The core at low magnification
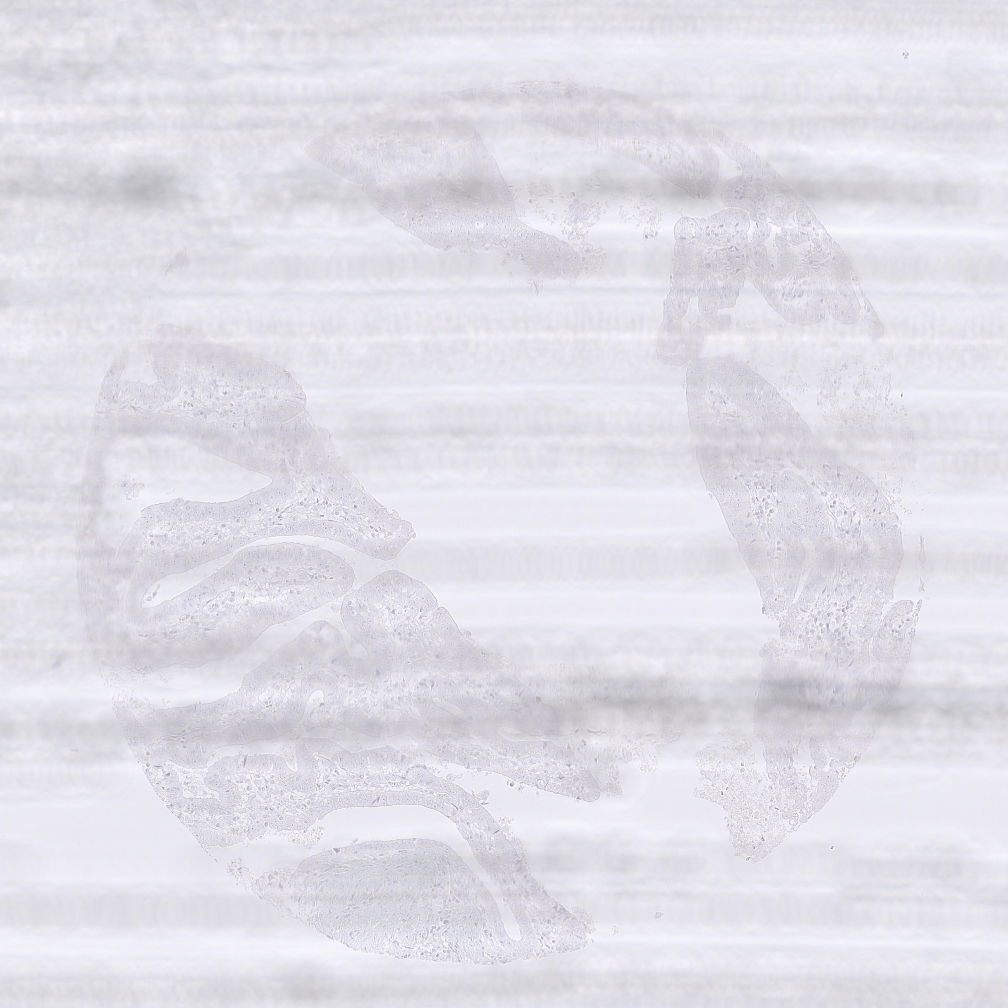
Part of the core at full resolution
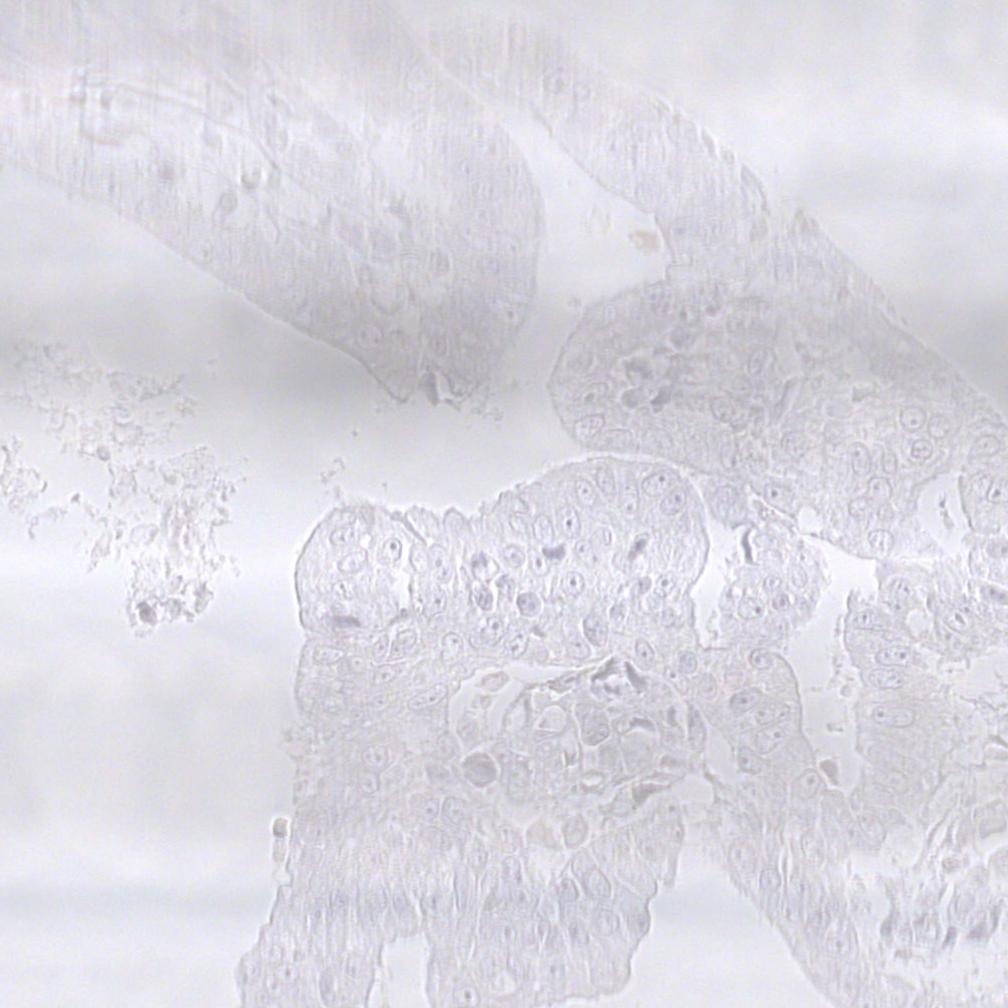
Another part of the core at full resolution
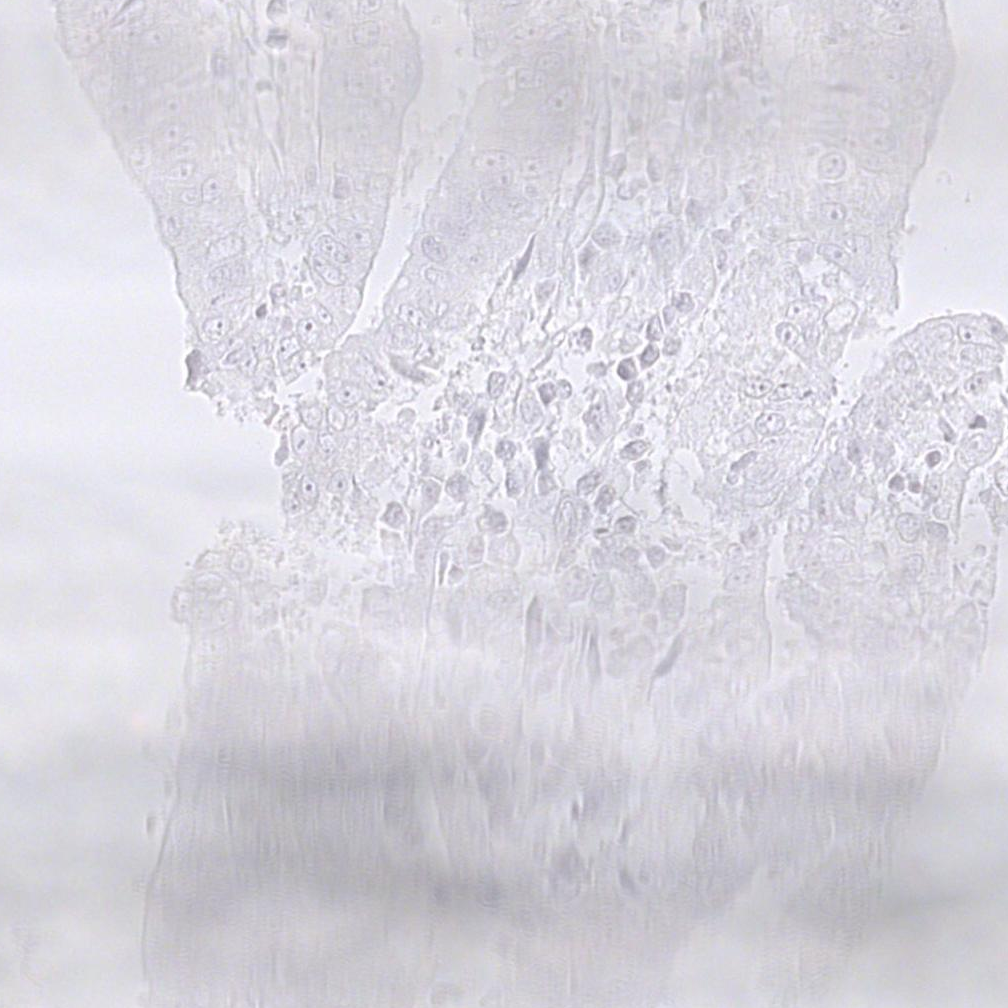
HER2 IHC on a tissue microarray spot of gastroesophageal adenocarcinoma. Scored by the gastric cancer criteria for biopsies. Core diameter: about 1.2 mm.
Score 0, which is negative.